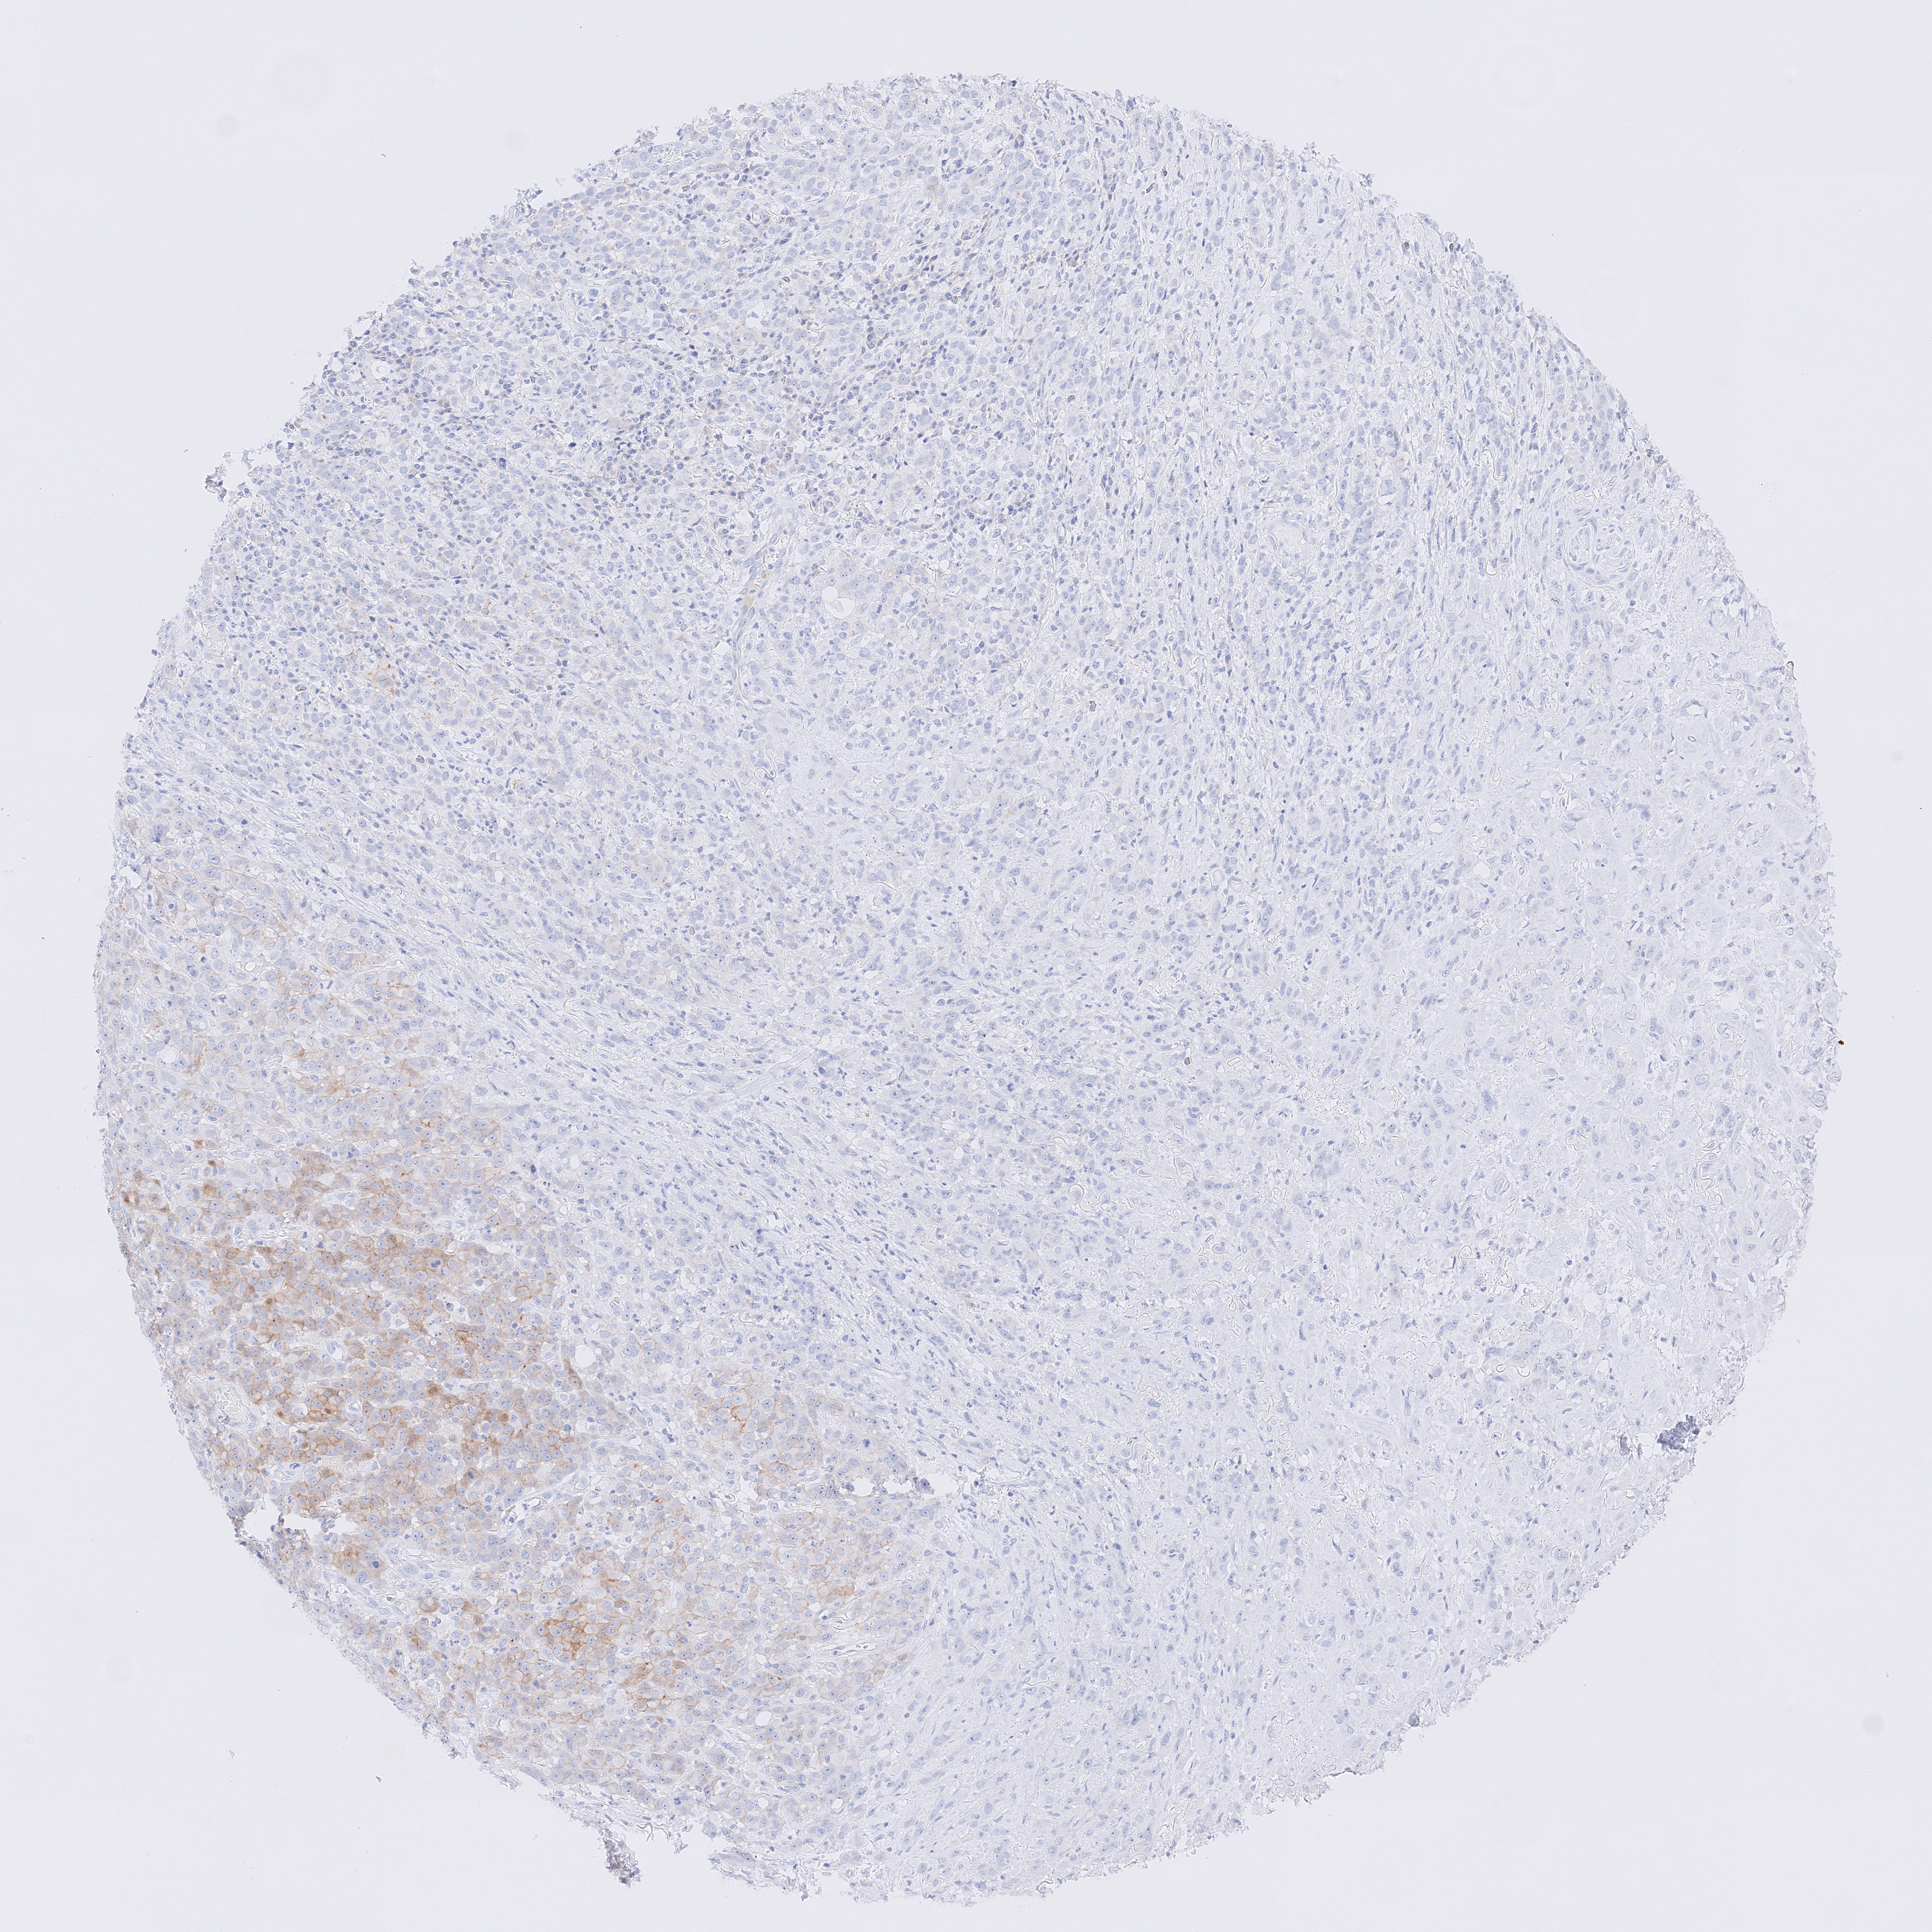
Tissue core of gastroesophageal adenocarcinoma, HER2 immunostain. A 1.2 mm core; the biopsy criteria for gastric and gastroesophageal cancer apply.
HER2 status: negative